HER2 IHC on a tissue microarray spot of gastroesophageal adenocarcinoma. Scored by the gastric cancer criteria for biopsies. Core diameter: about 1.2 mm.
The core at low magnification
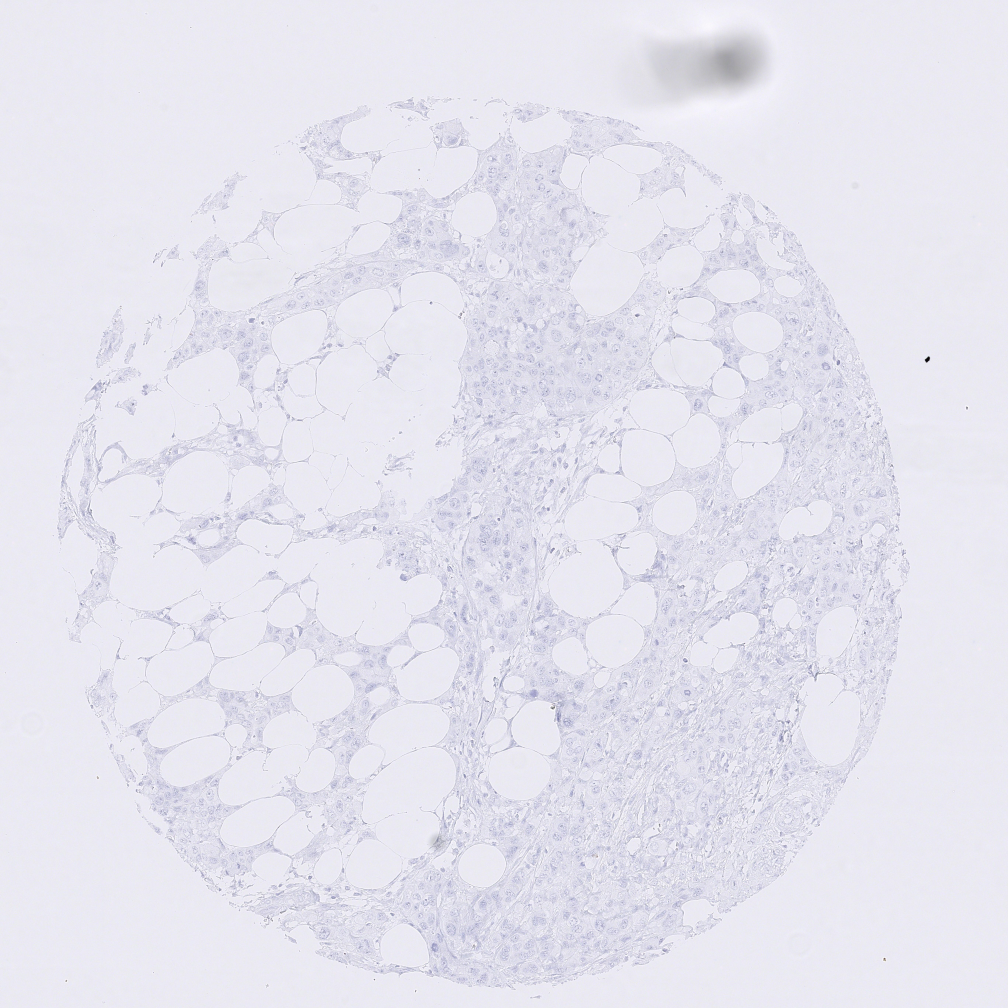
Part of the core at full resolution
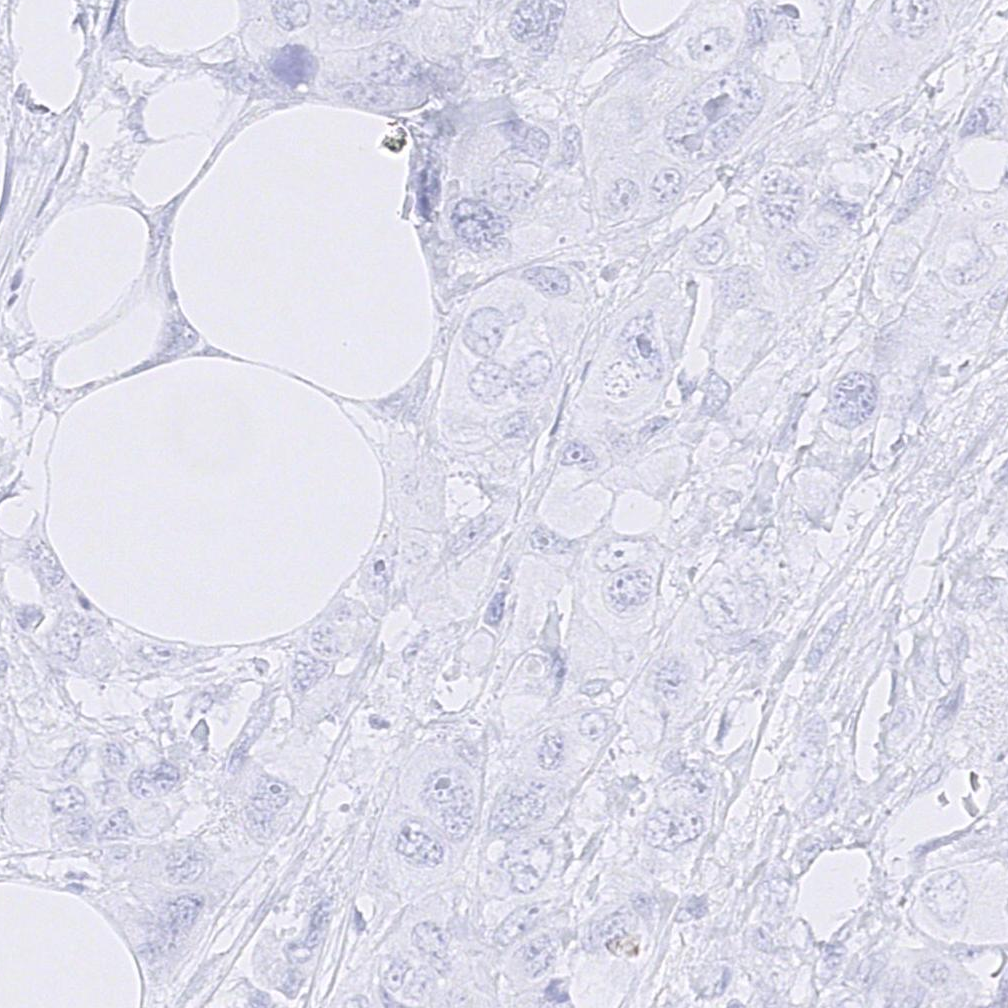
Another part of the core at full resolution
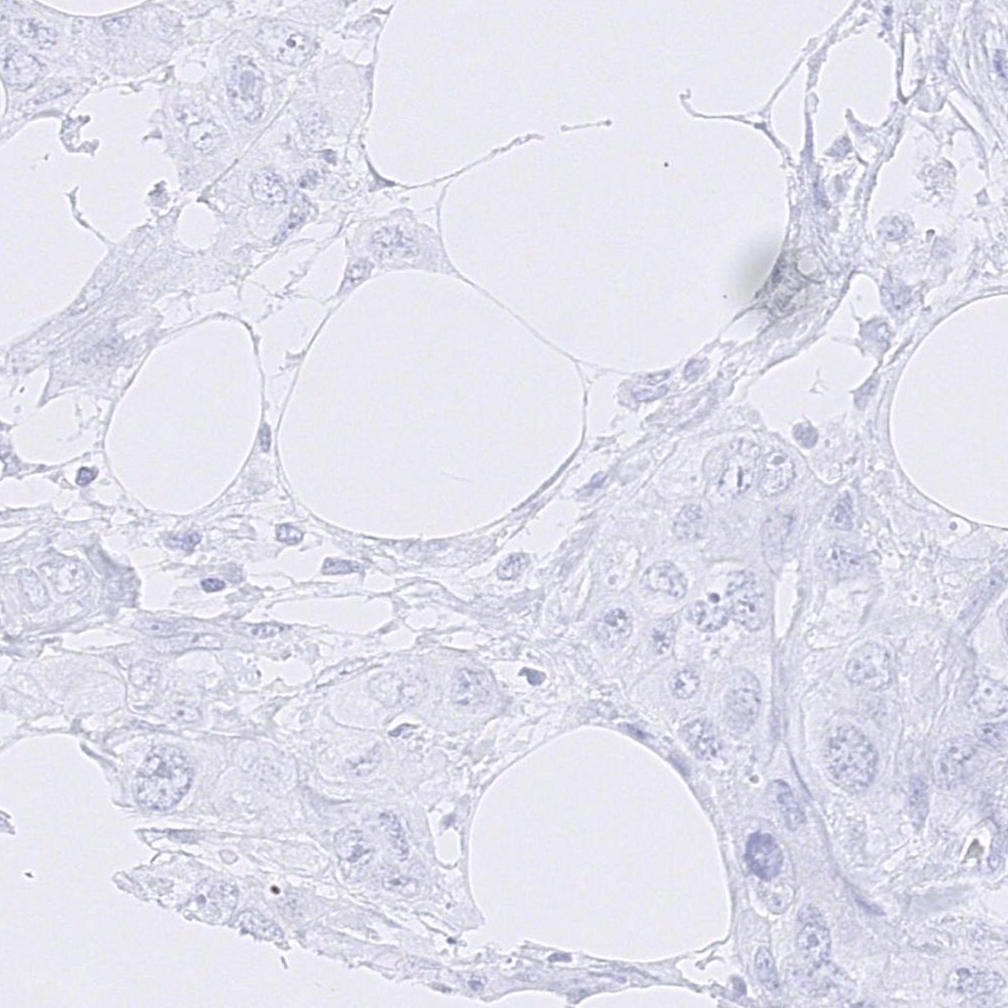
HER2 IHC score: 0 (negative).